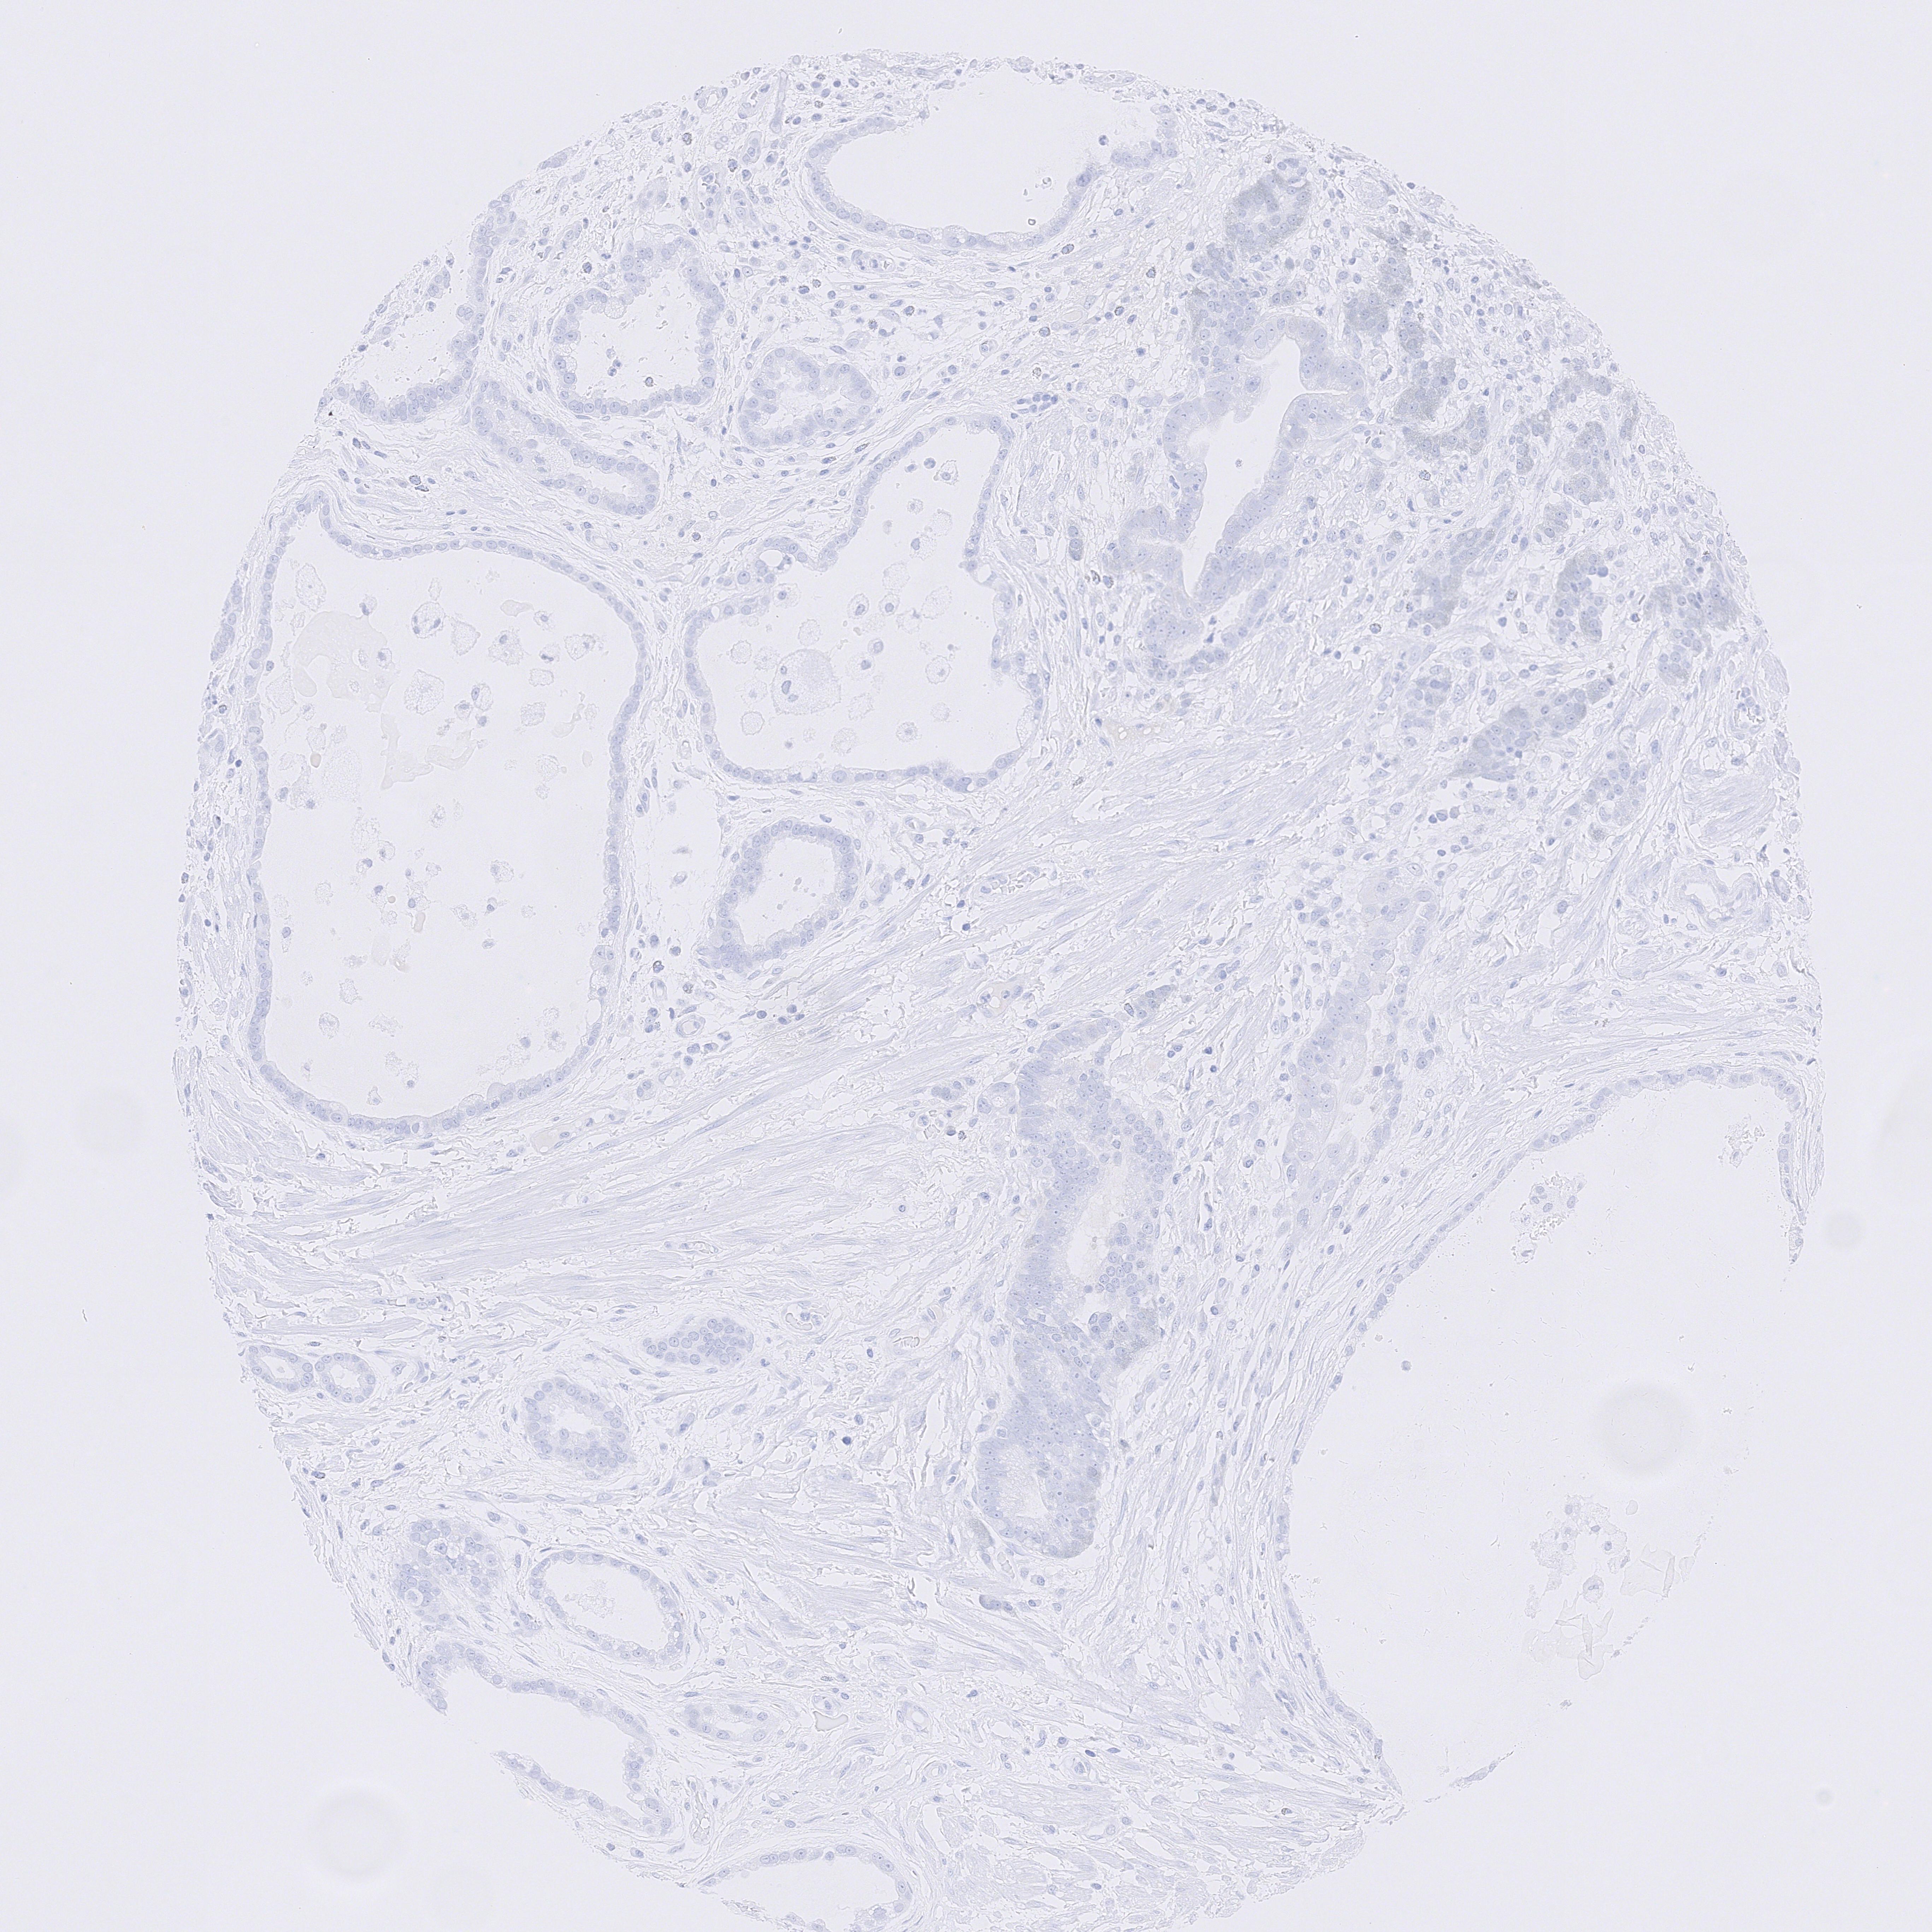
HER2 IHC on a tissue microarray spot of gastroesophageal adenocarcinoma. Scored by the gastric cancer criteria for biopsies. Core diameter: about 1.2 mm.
IHC score: 0
Interpretation: negative